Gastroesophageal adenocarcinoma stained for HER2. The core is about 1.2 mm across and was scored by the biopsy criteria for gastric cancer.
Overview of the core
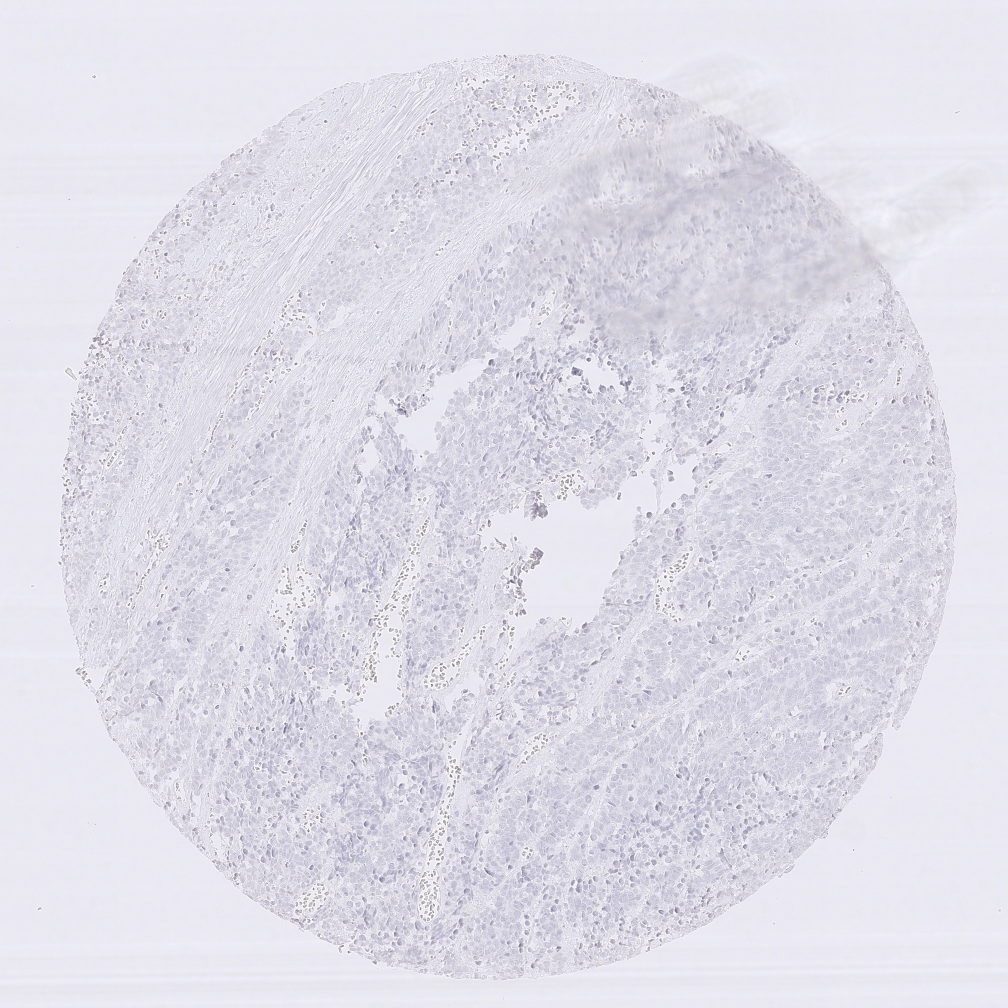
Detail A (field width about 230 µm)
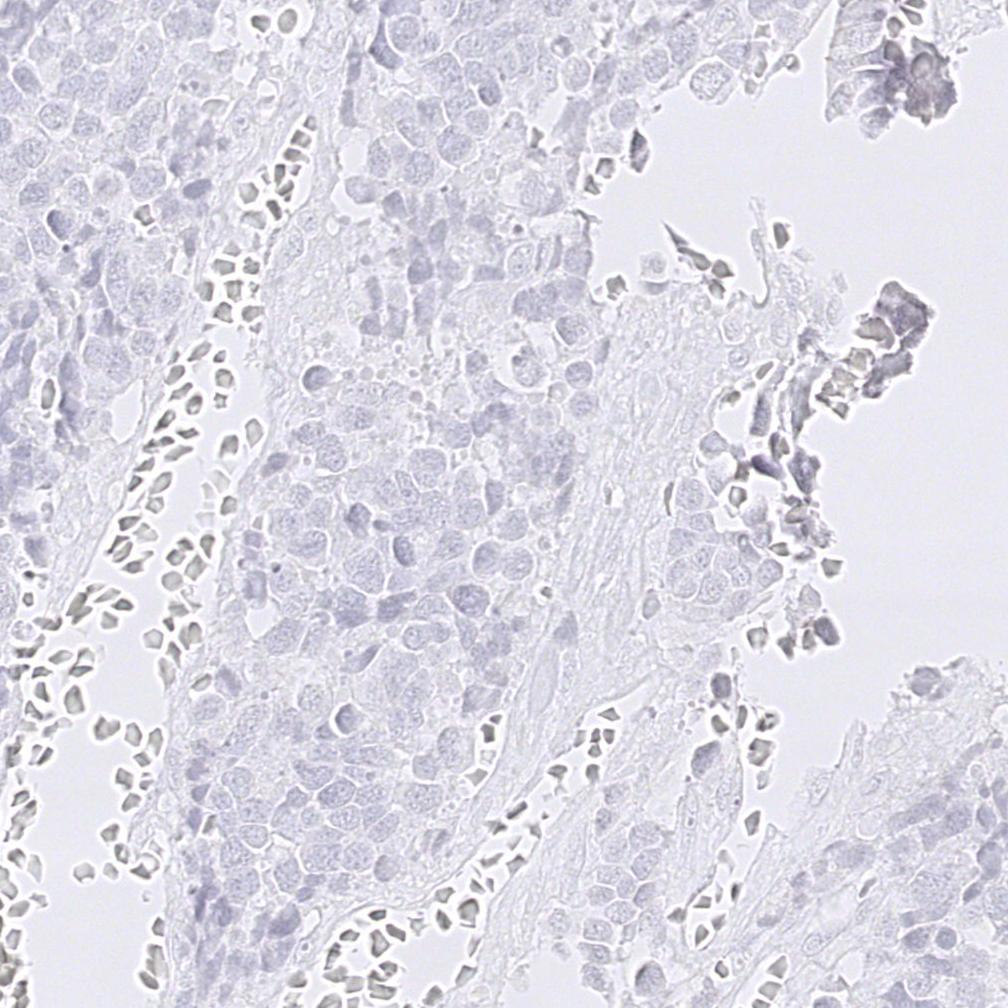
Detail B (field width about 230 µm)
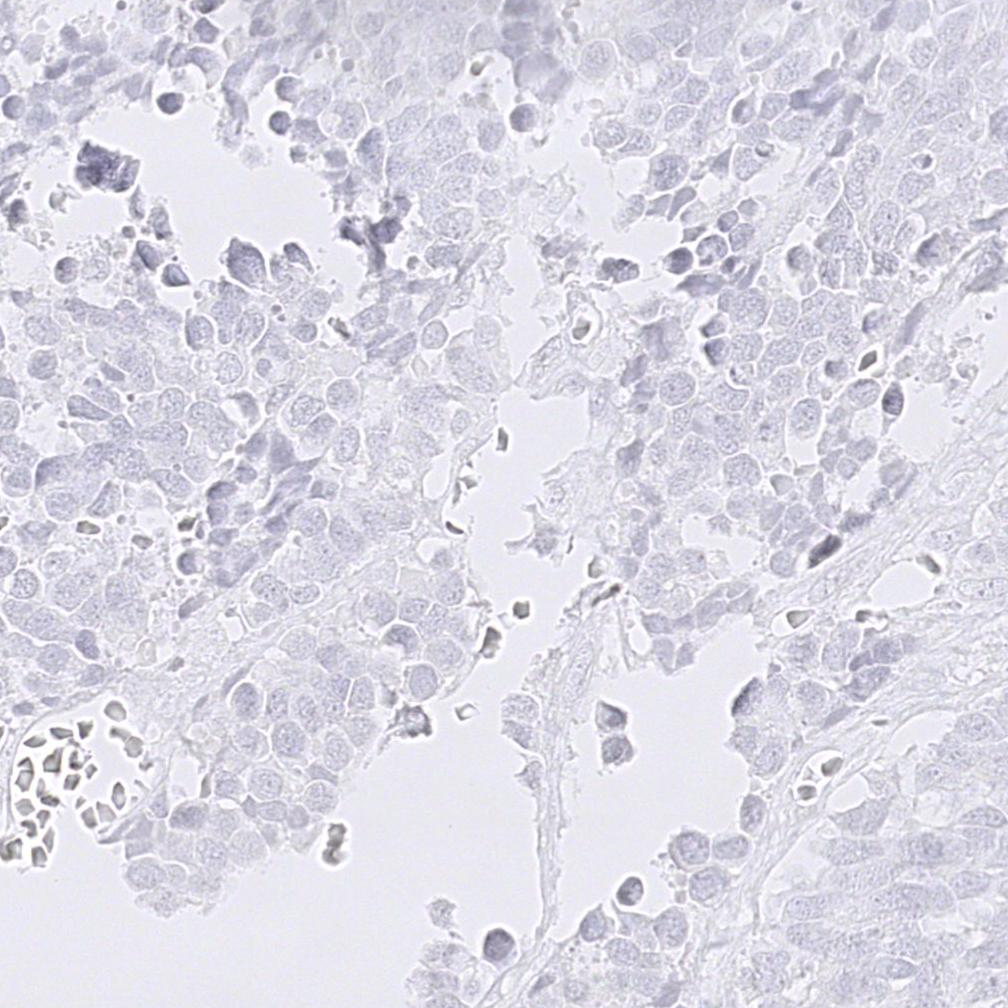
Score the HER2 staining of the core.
HER2 IHC score: 0, negative. This score means no membrane staining, or staining in fewer than 5 tumor cells.